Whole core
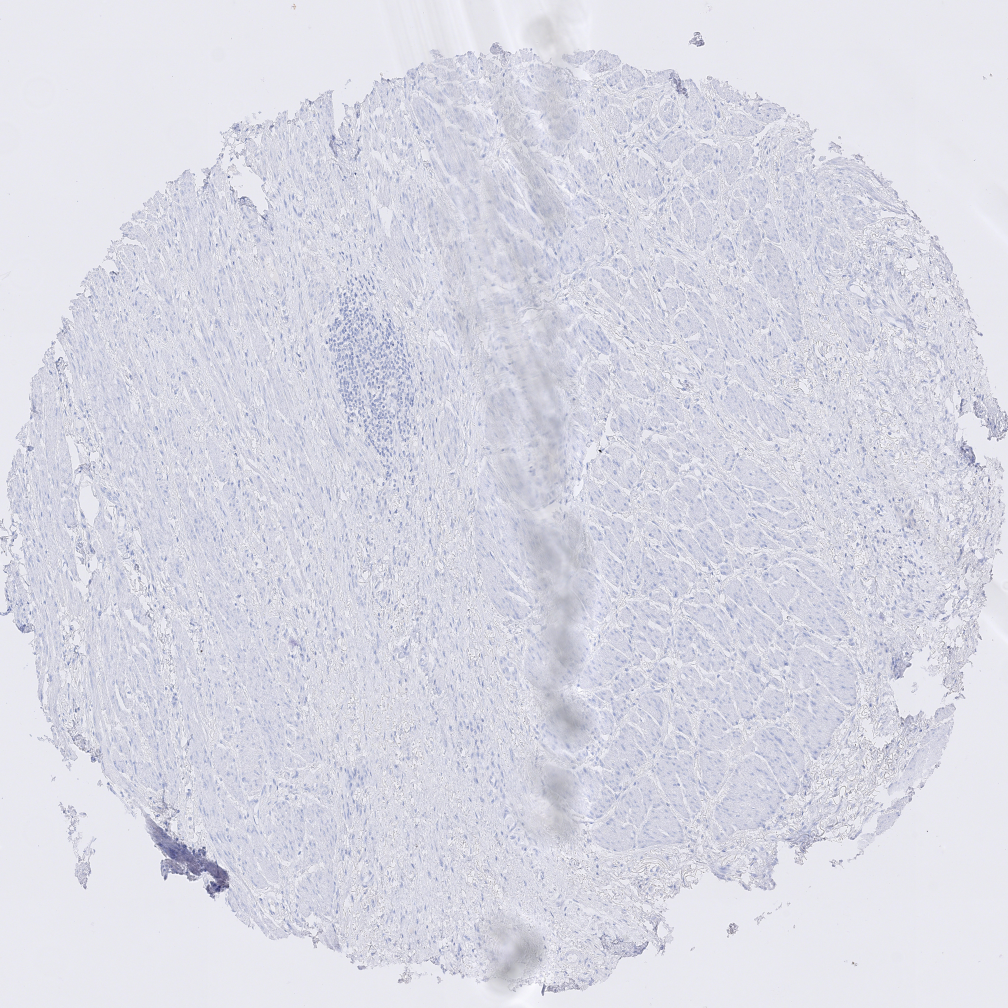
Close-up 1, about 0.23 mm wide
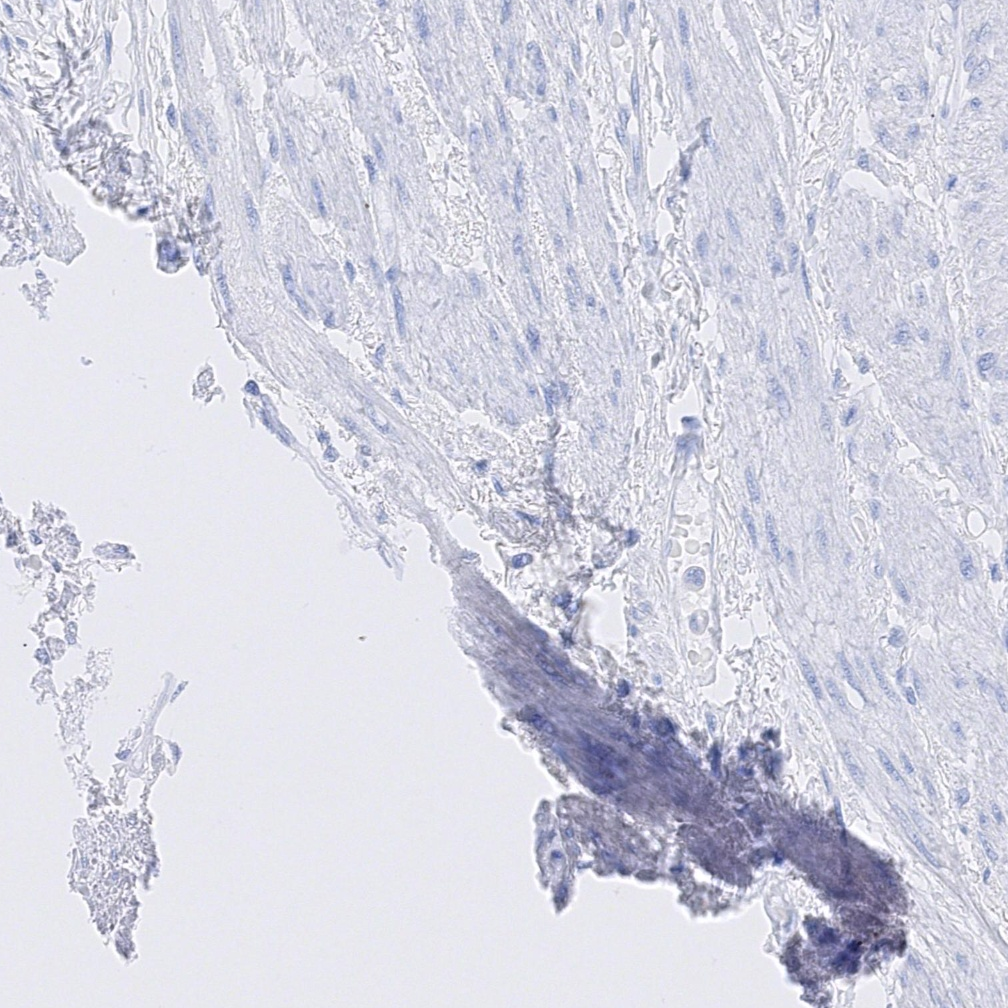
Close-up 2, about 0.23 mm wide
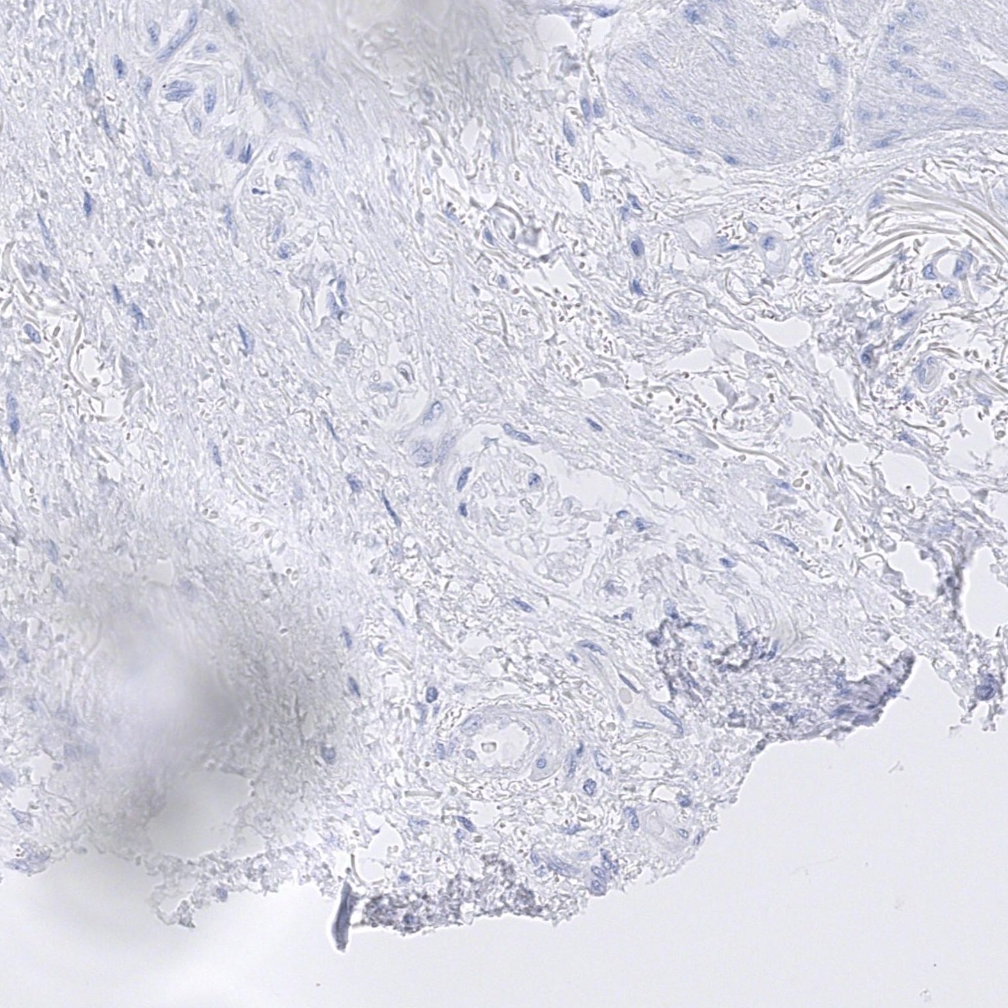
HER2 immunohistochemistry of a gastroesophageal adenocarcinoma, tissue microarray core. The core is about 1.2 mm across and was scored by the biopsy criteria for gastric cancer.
HER2 status: negative